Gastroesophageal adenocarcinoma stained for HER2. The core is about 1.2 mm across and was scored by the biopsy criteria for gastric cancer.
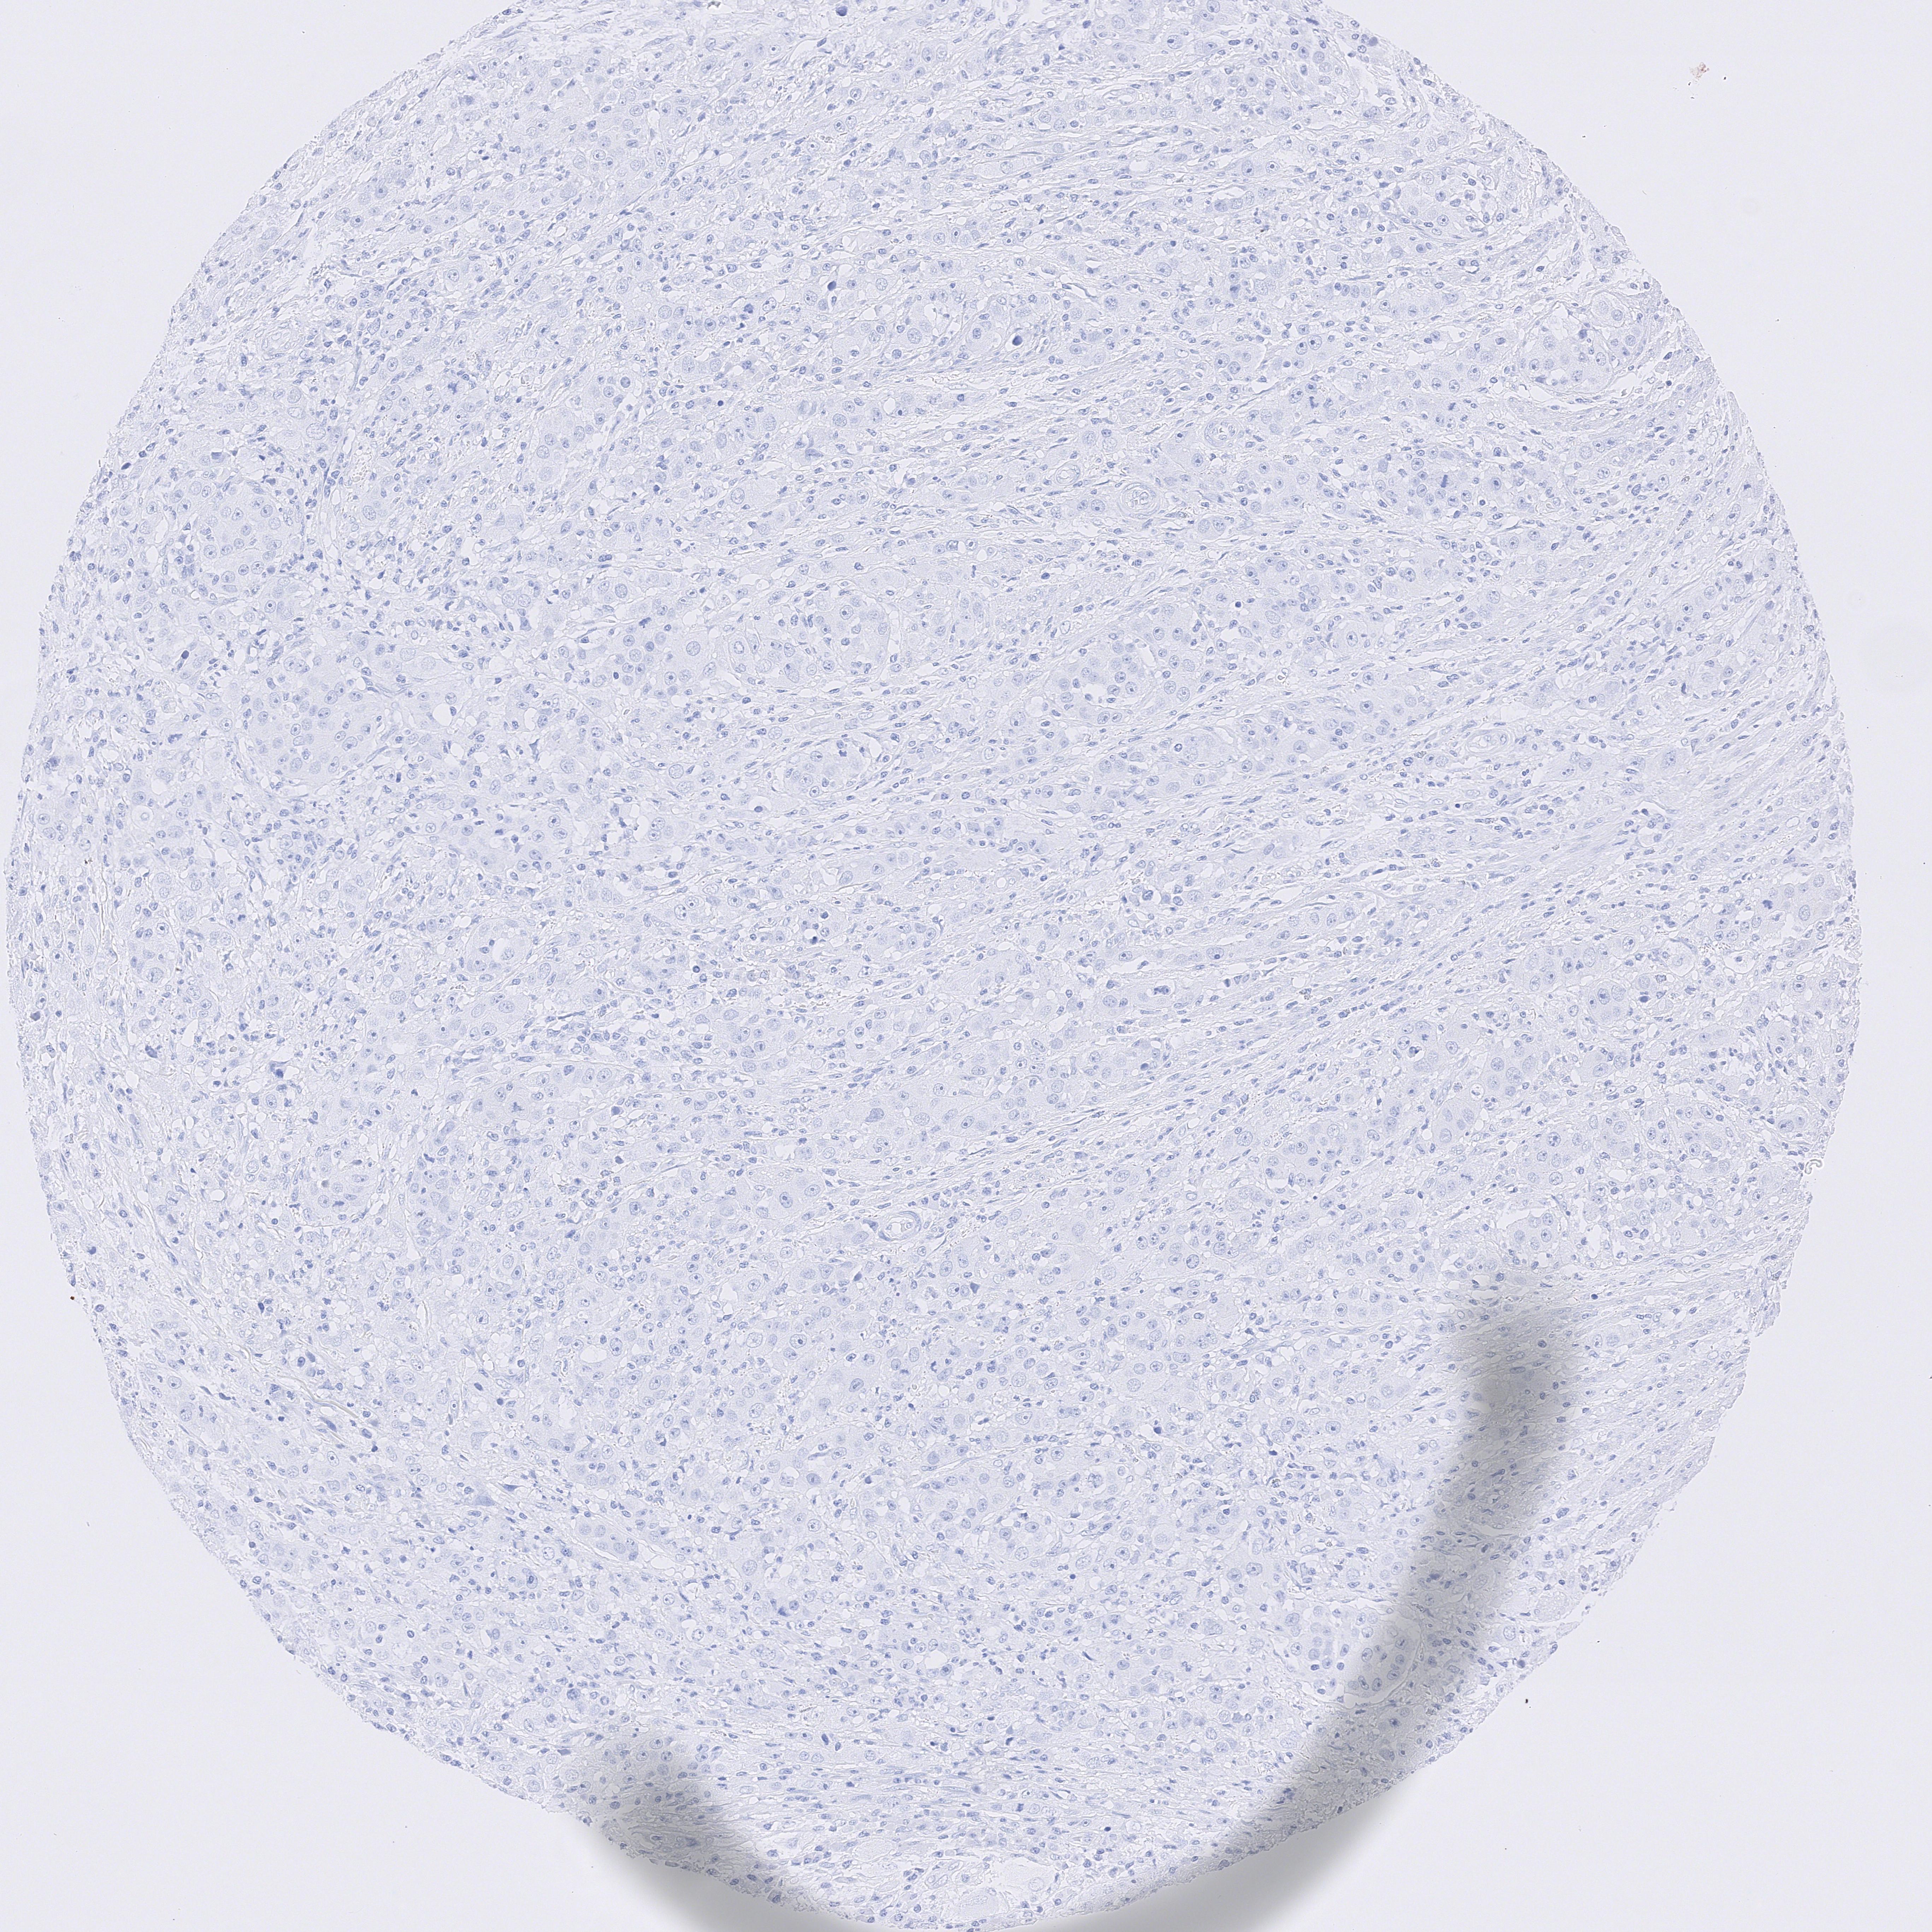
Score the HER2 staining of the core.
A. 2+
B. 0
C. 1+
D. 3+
B. 0